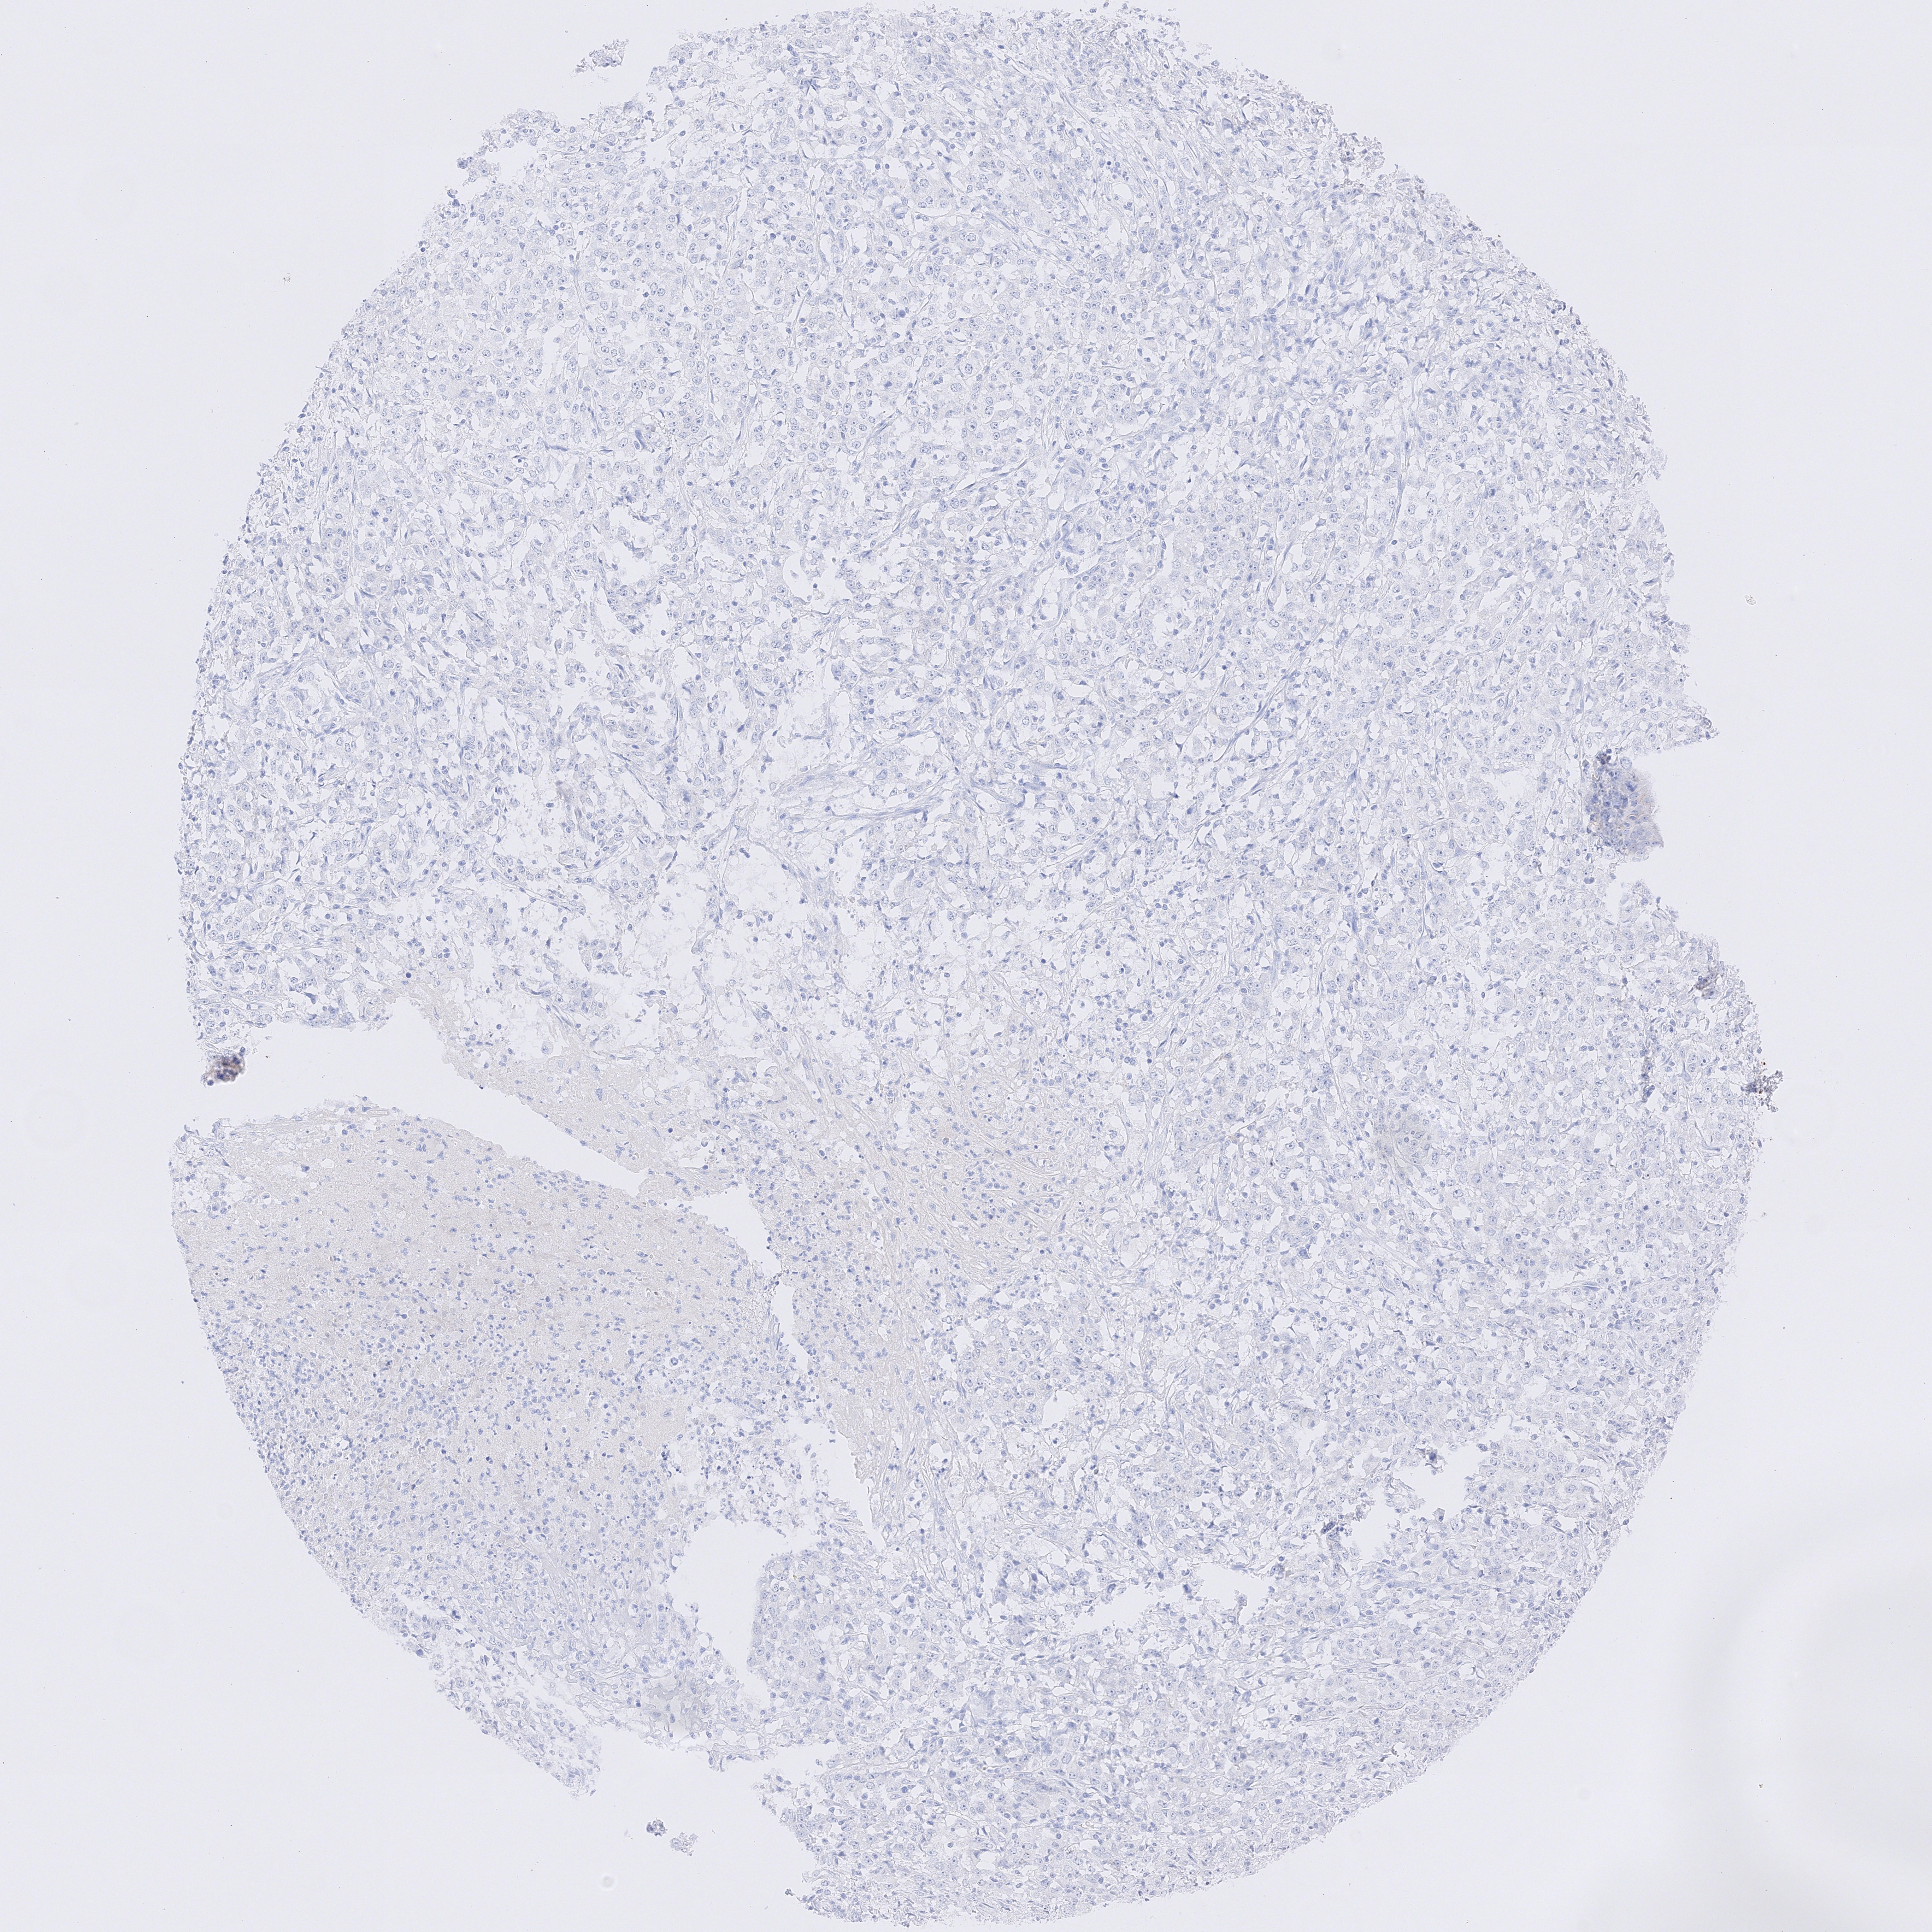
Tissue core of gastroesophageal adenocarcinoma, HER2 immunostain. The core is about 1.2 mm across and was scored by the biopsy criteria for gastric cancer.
HER2 status: negative